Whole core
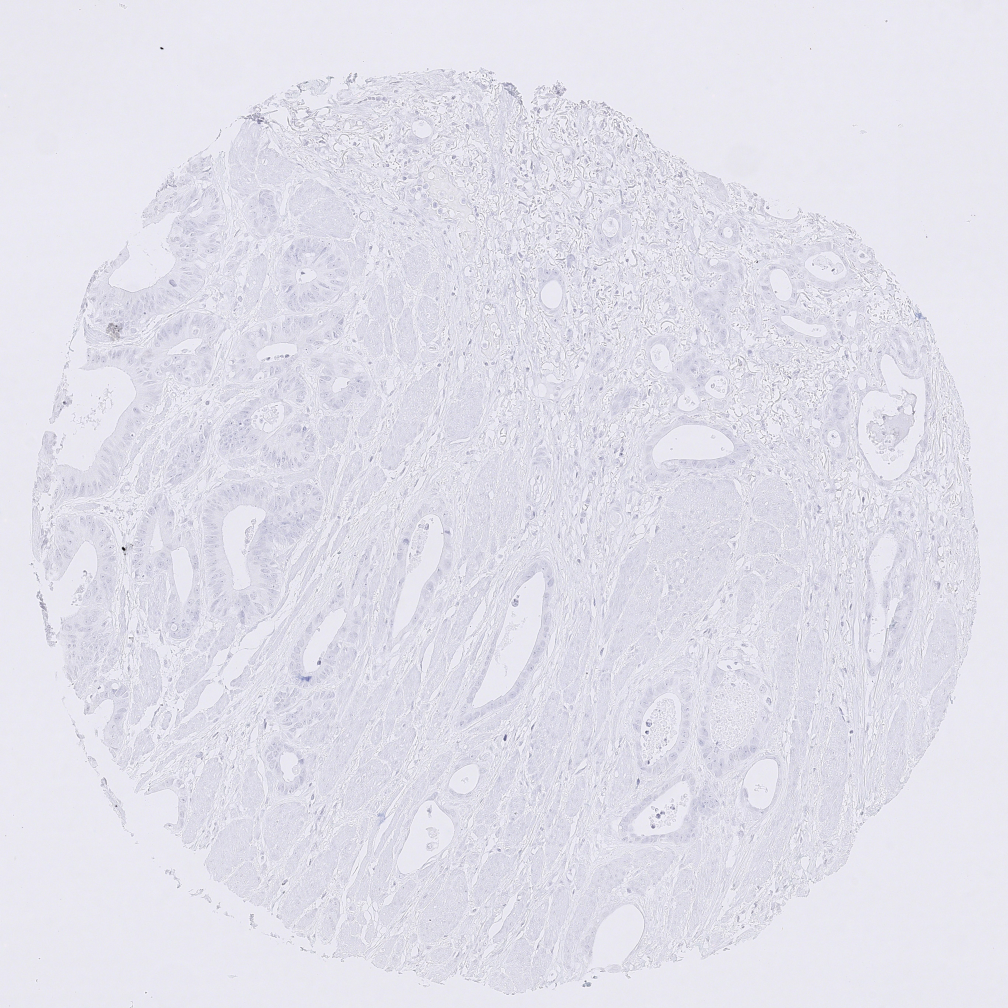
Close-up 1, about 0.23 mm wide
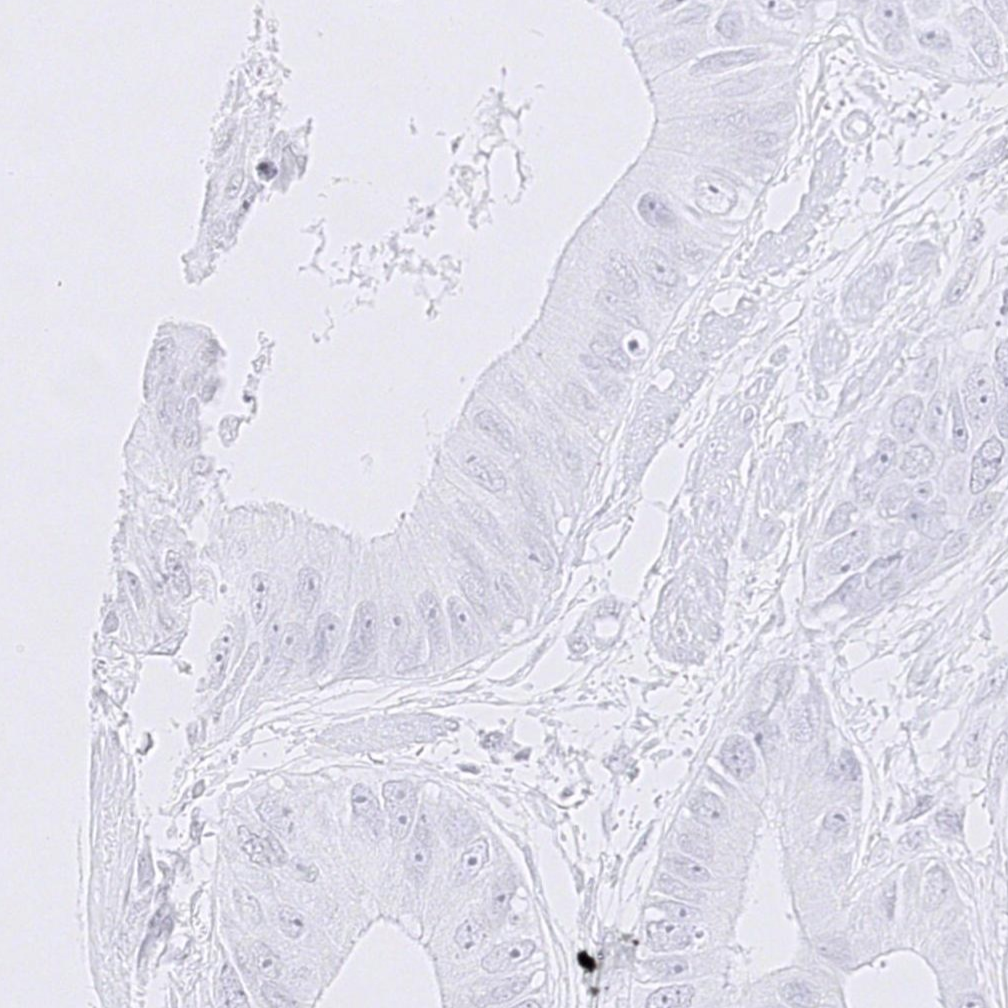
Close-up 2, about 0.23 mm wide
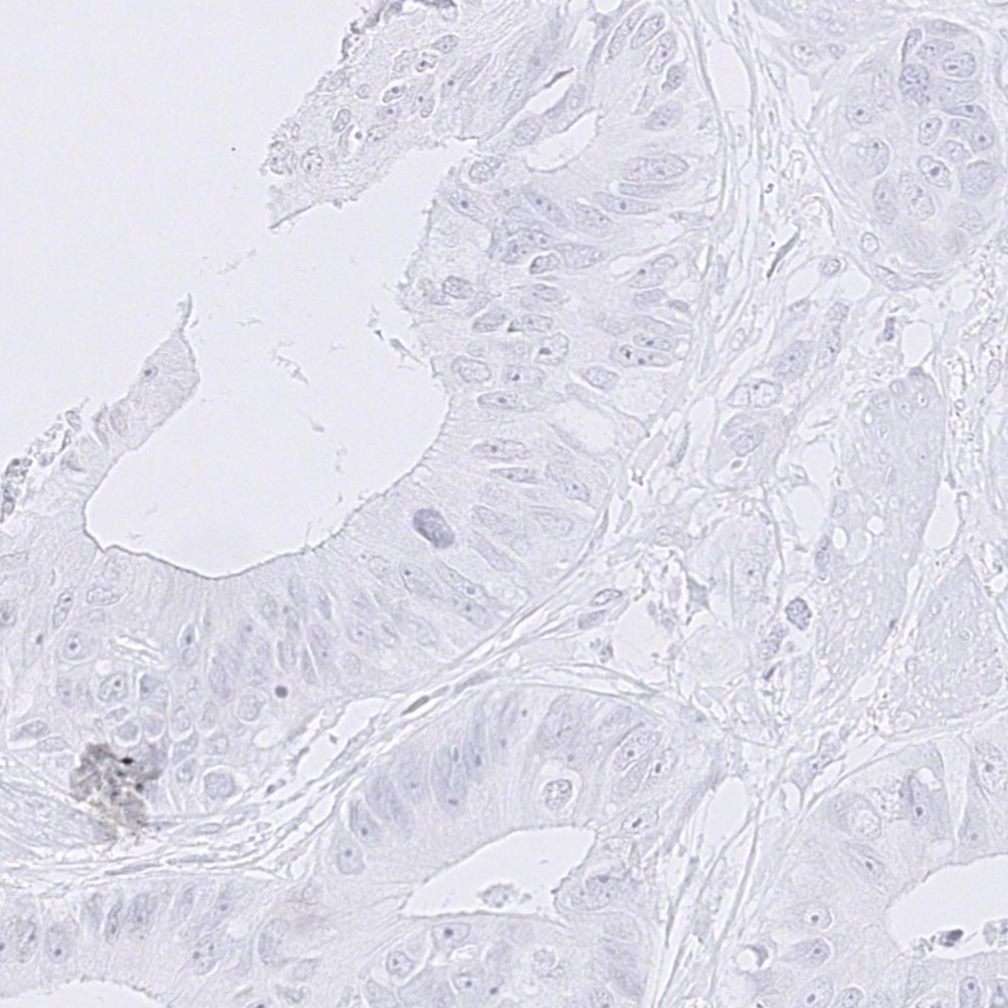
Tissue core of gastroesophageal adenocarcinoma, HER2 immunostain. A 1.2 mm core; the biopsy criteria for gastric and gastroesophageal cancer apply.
{"her2_score": "0", "interpretation": "negative"}